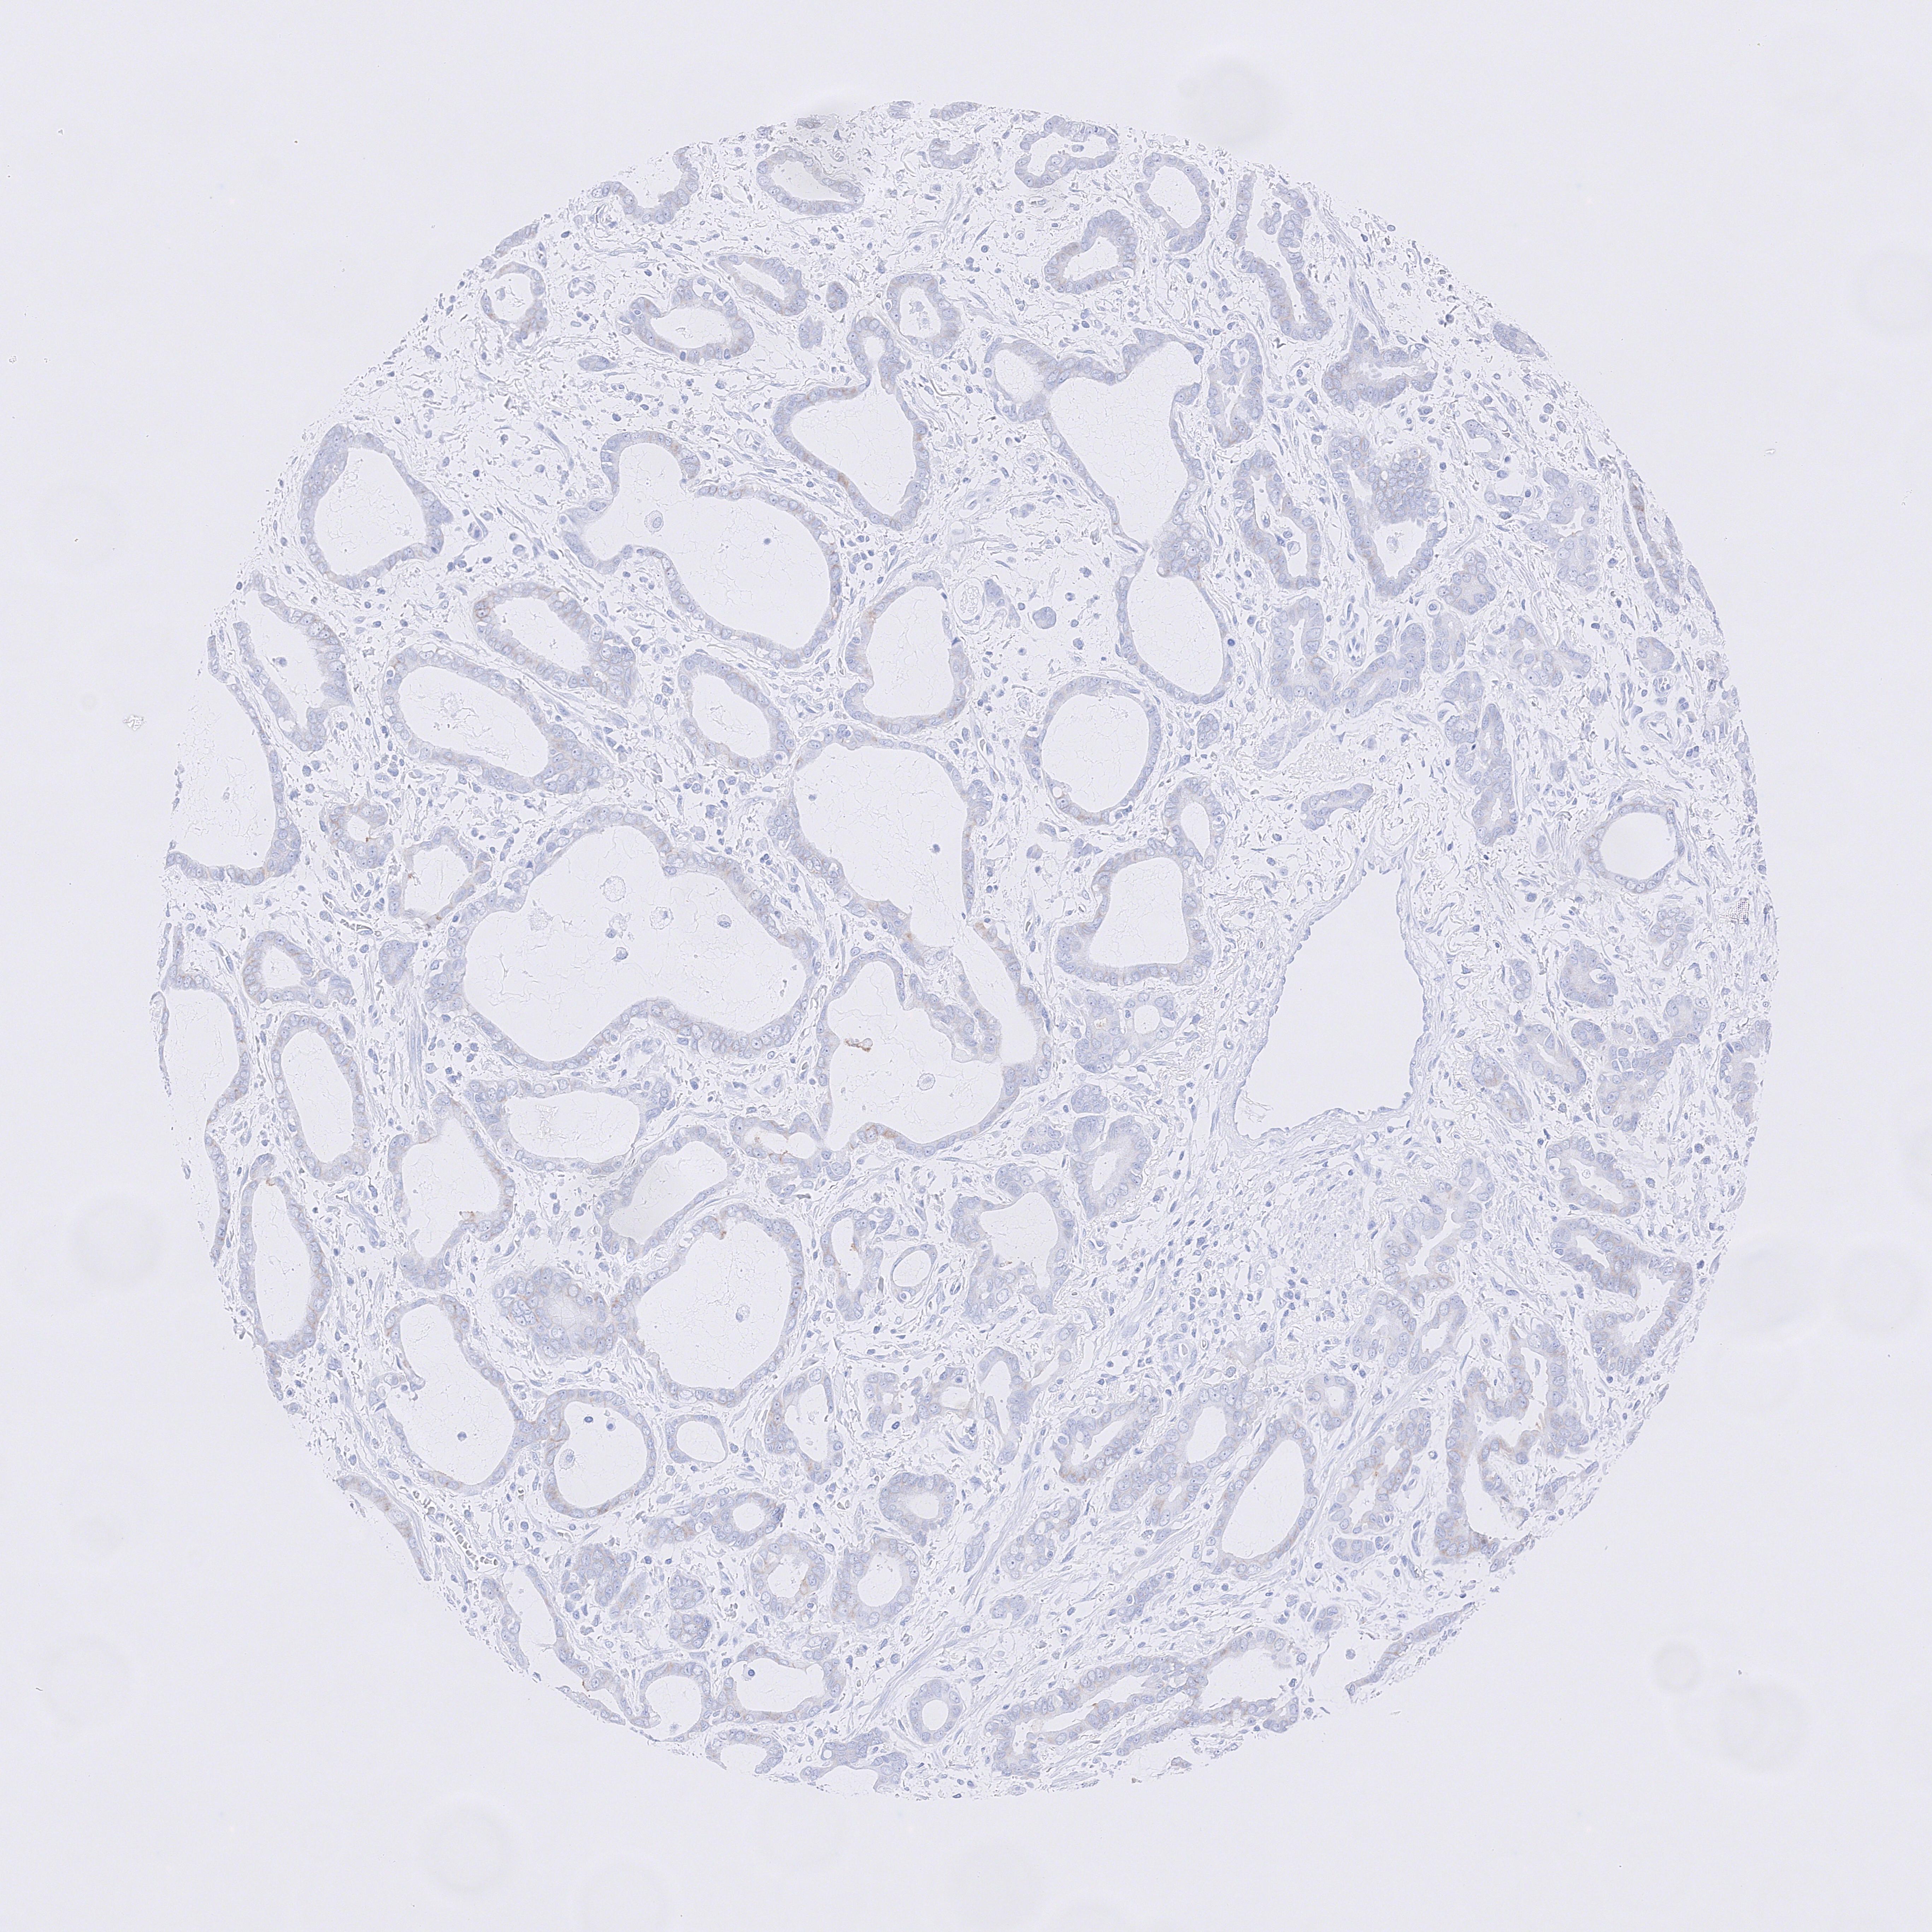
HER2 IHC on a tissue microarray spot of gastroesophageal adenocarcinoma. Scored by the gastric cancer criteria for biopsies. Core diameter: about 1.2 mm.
IHC score: 0
Interpretation: negative